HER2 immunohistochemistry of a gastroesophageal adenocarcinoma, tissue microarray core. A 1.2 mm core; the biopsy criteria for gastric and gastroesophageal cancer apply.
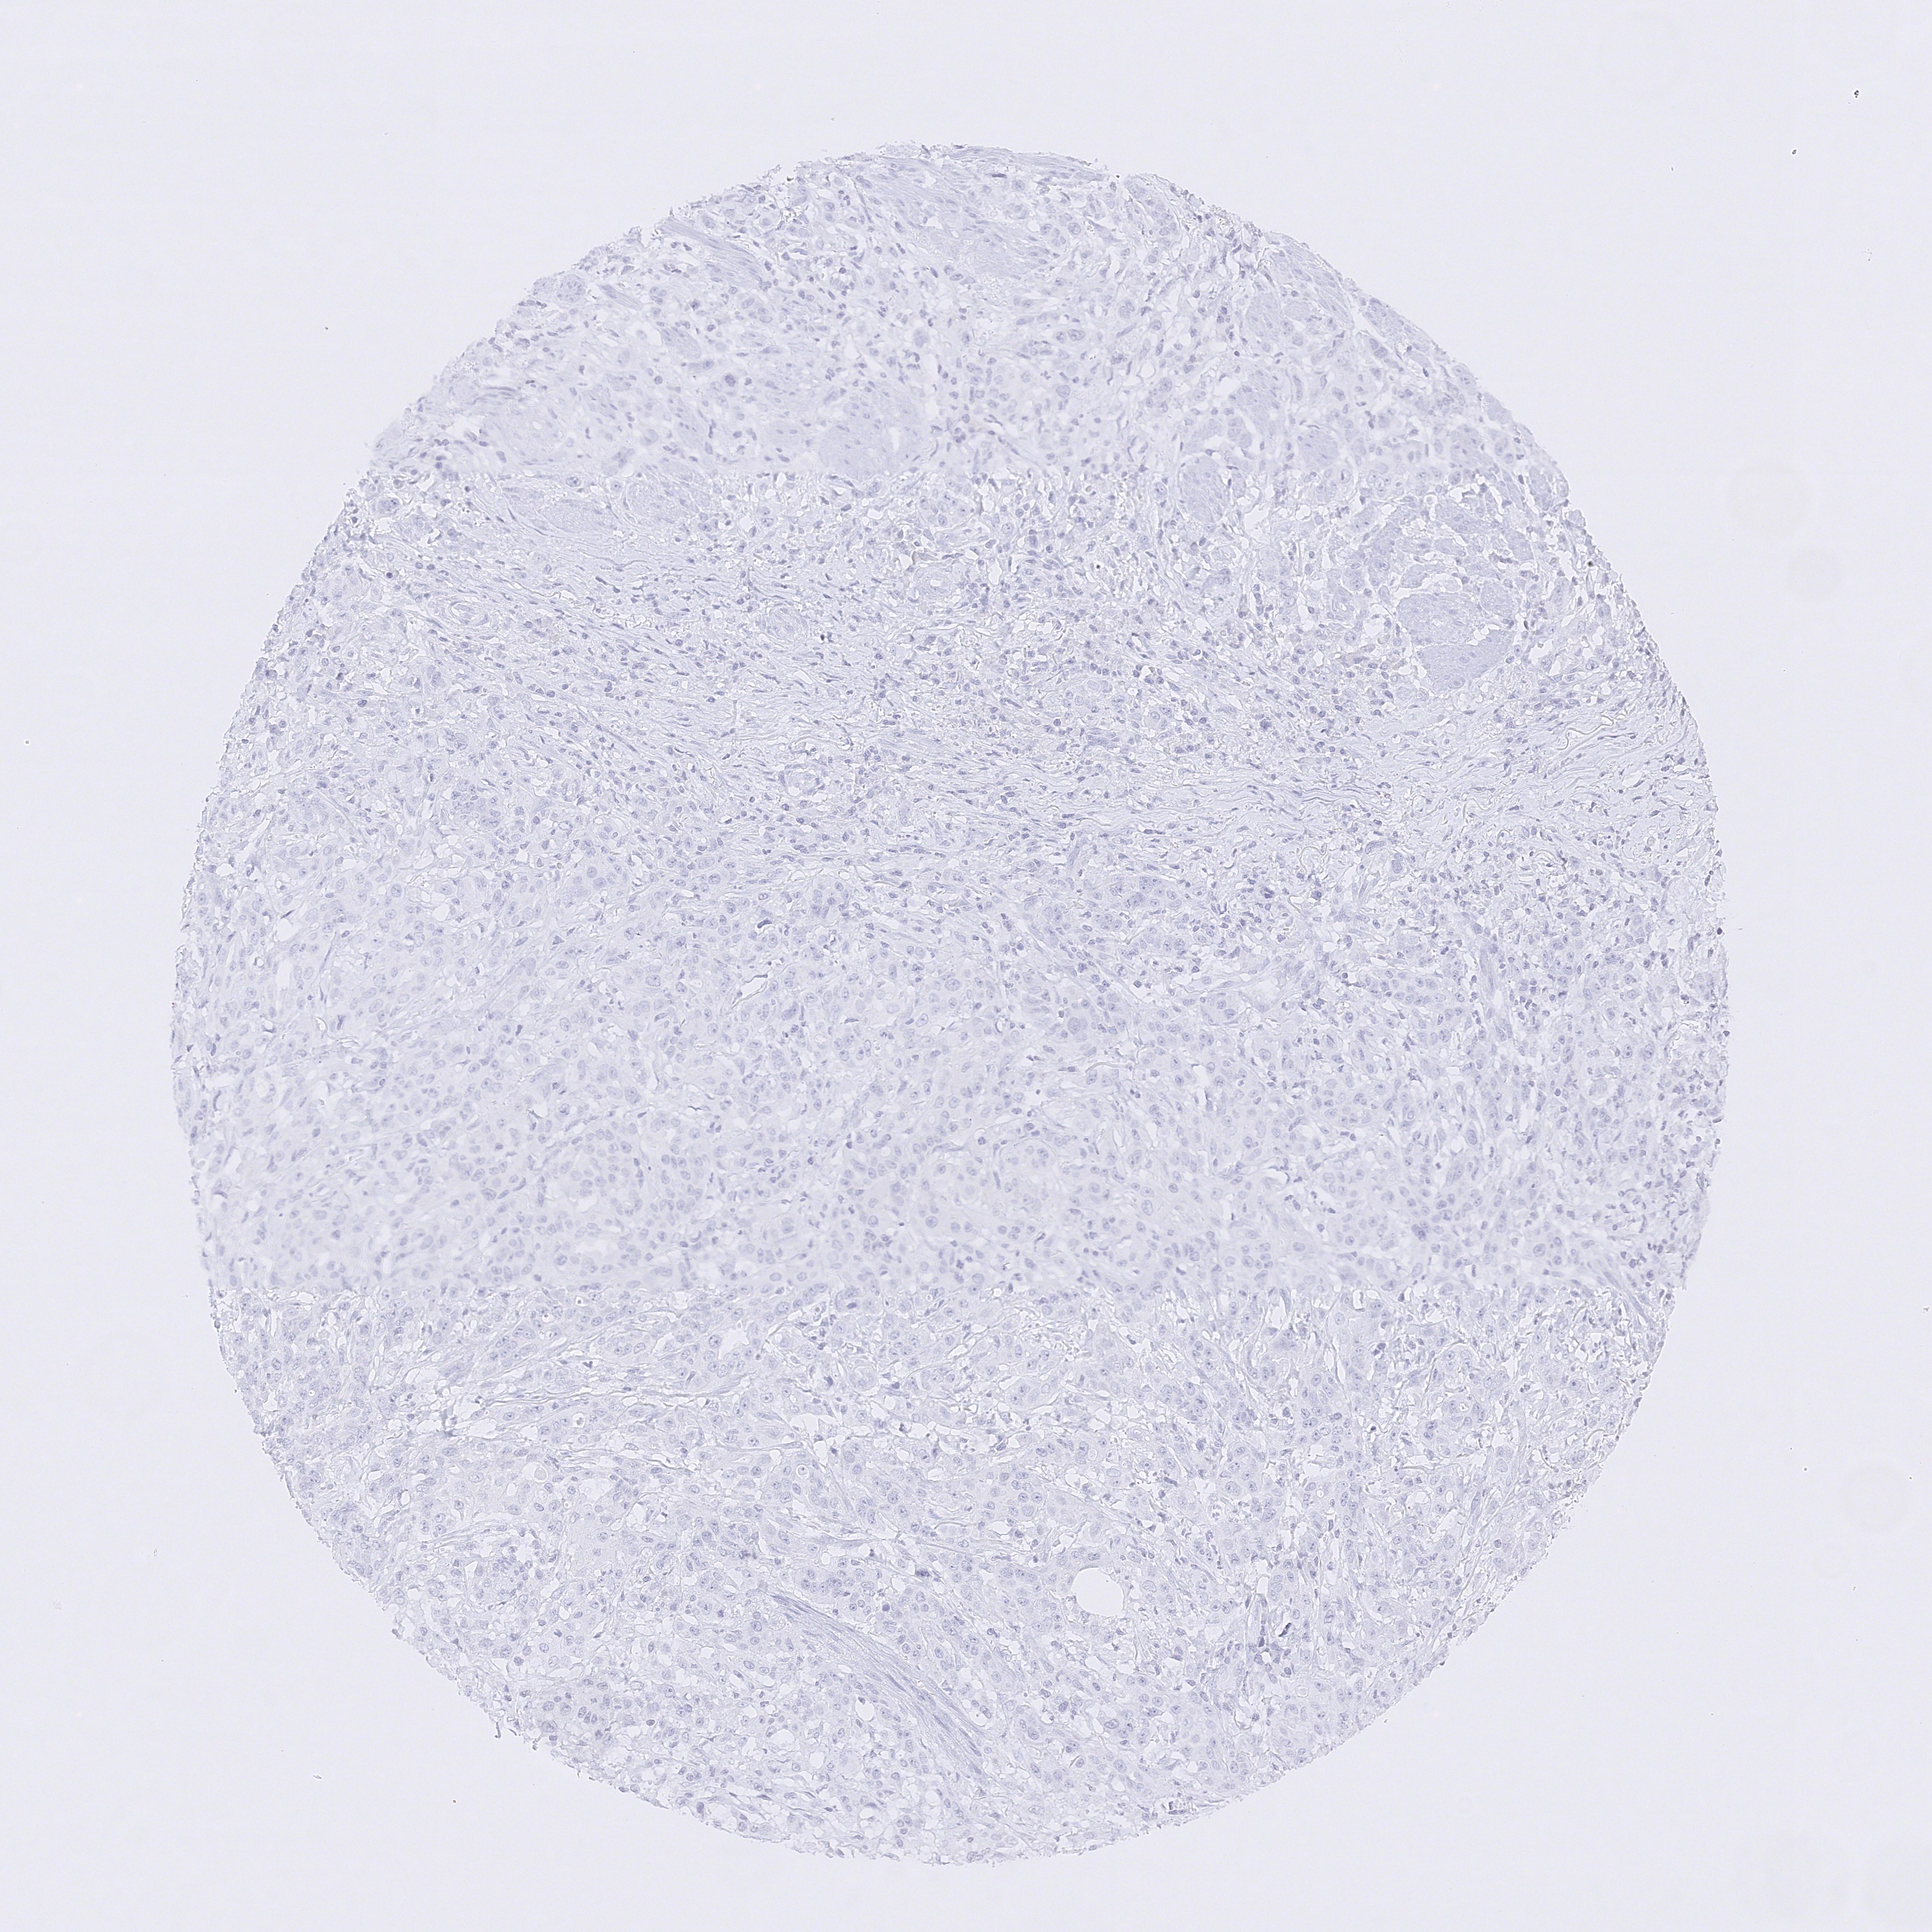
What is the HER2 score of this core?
HER2 IHC score: 0 (negative).